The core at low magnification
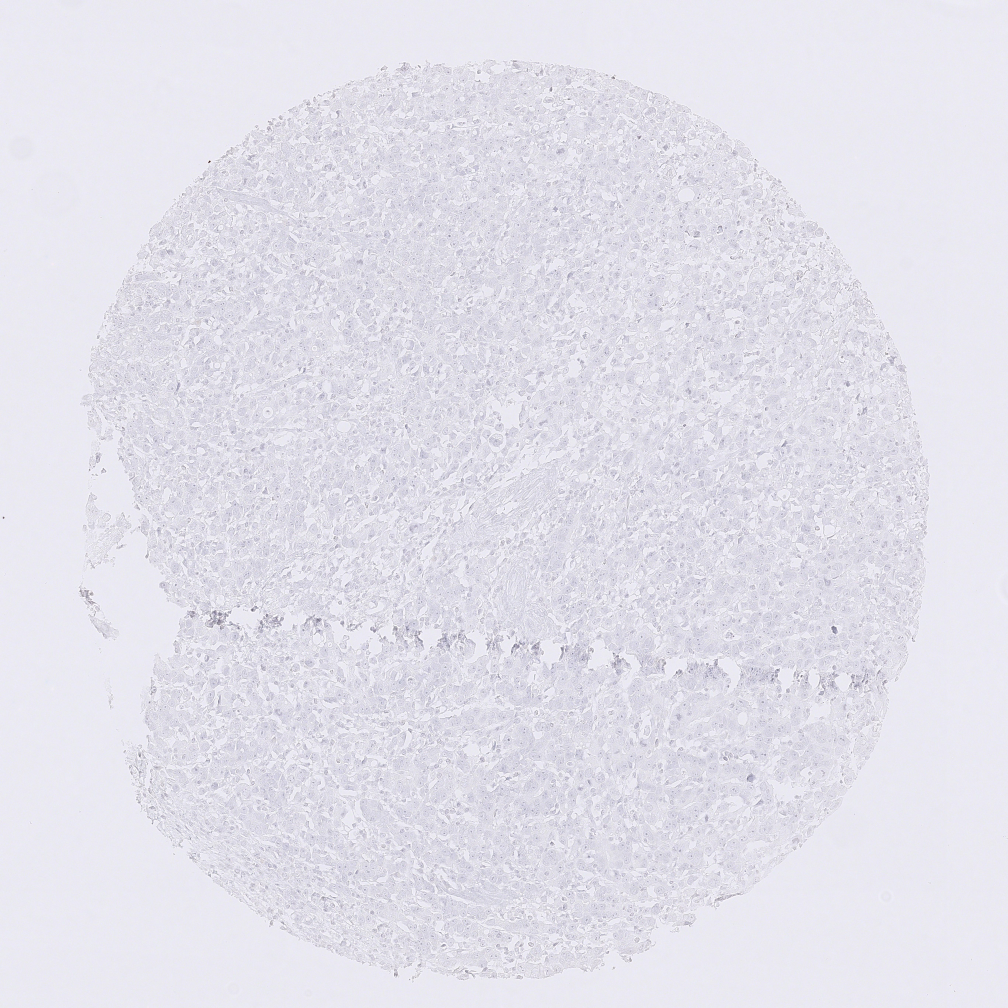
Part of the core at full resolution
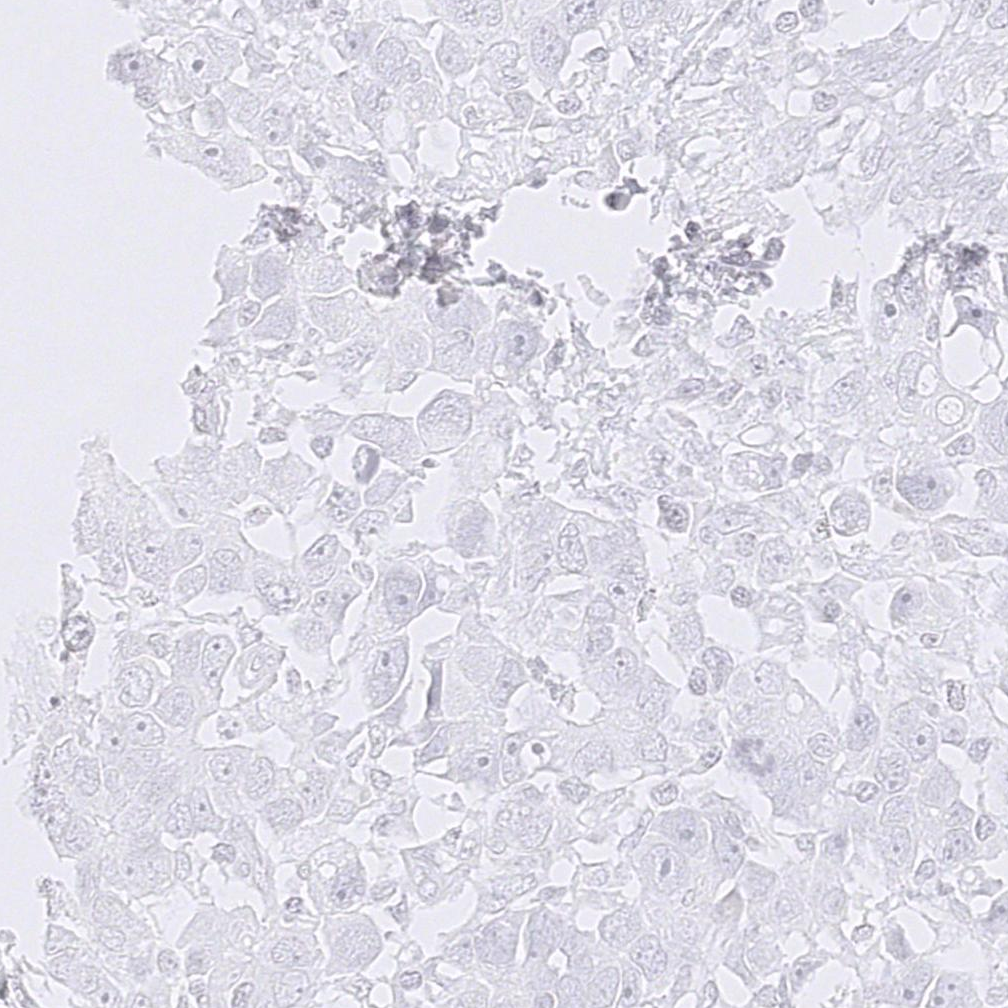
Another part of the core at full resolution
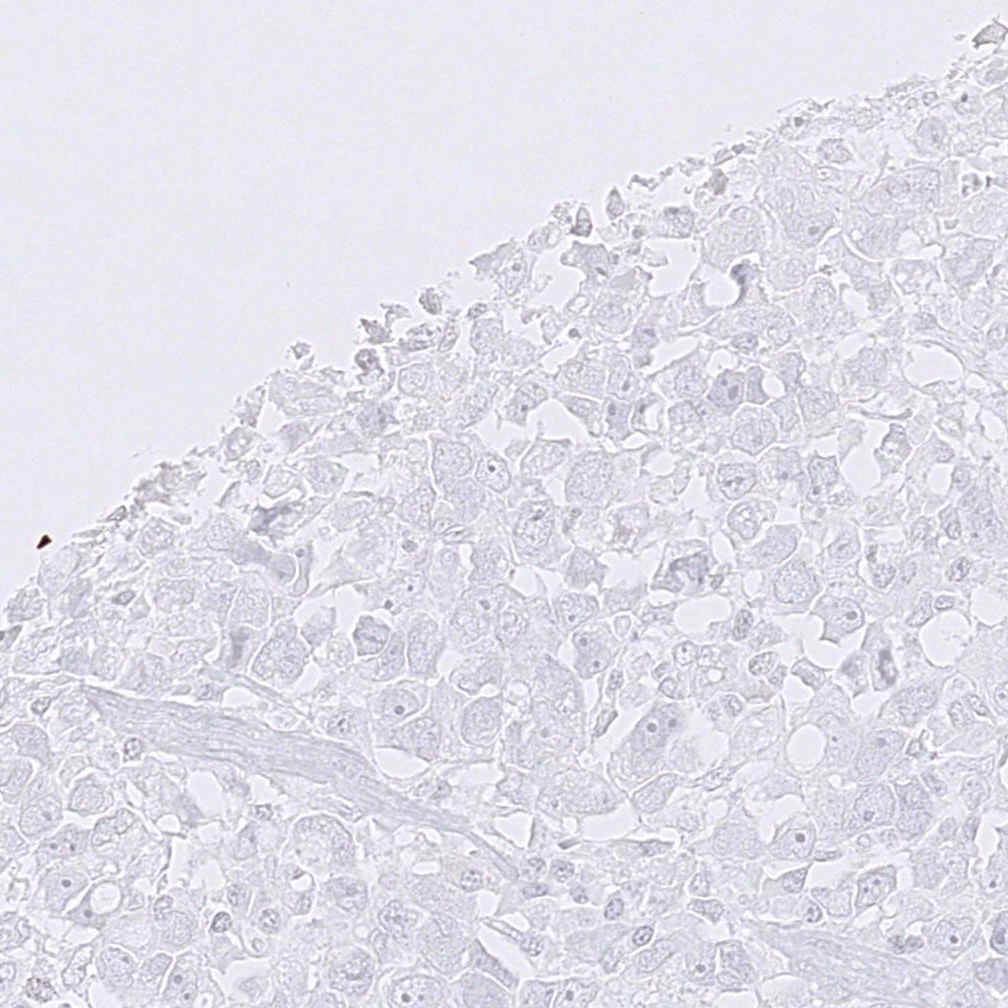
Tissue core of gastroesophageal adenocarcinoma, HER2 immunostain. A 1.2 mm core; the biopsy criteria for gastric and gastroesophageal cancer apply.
HER2 IHC score: 0
Interpretation: negative